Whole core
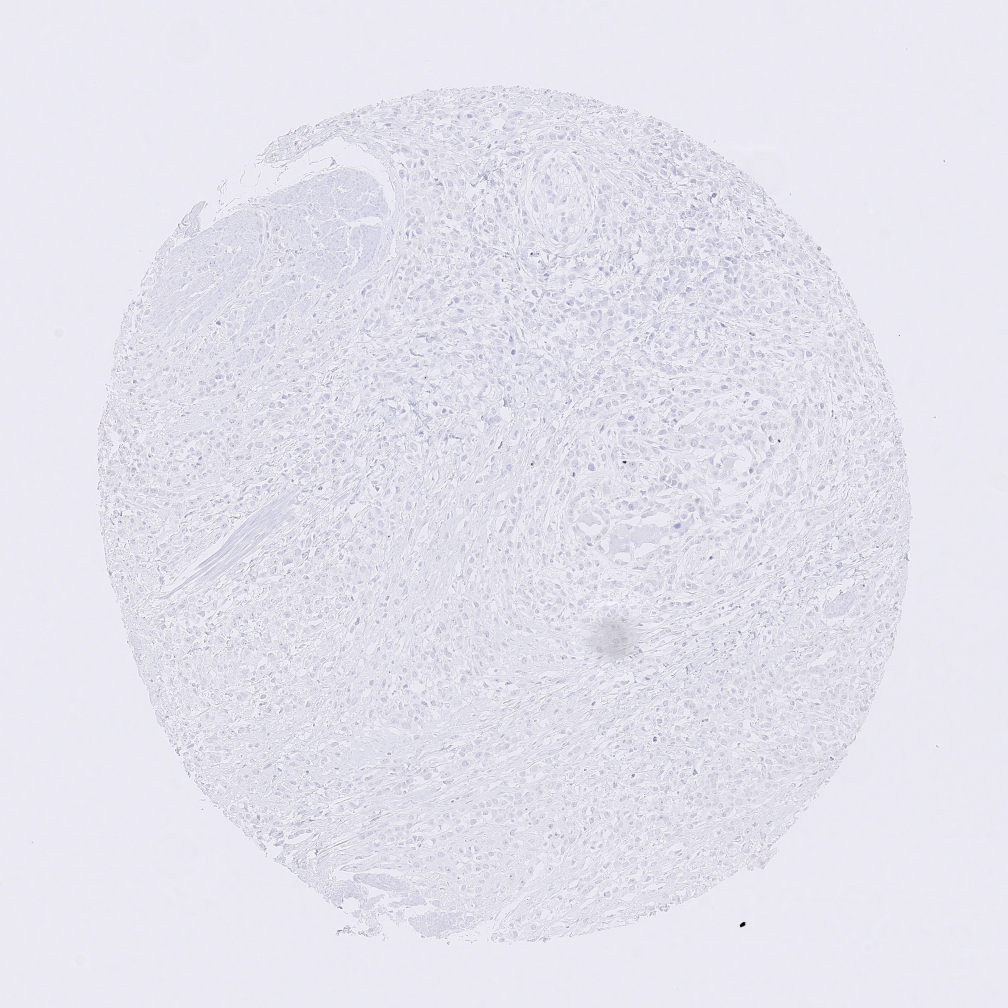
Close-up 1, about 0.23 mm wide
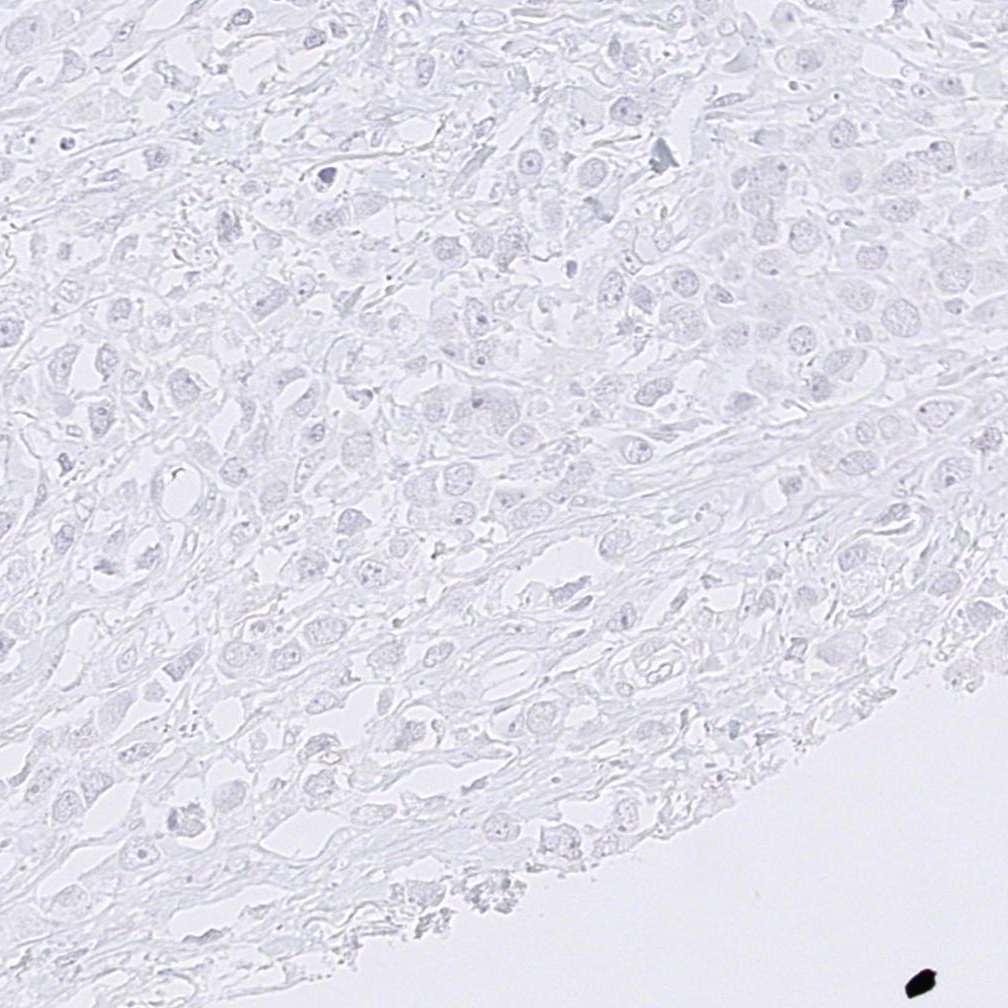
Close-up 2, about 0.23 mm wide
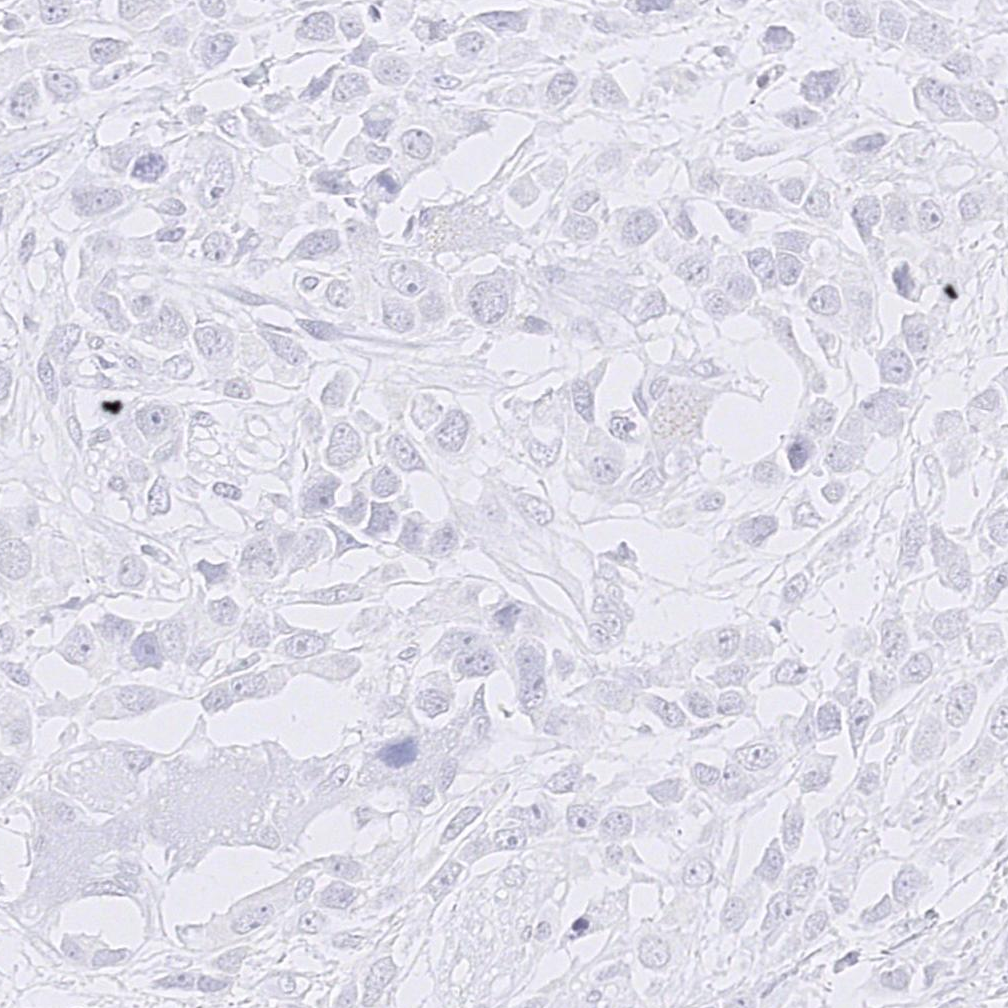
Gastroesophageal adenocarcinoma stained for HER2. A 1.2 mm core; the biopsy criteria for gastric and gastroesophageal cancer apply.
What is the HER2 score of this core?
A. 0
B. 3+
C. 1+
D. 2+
A. 0